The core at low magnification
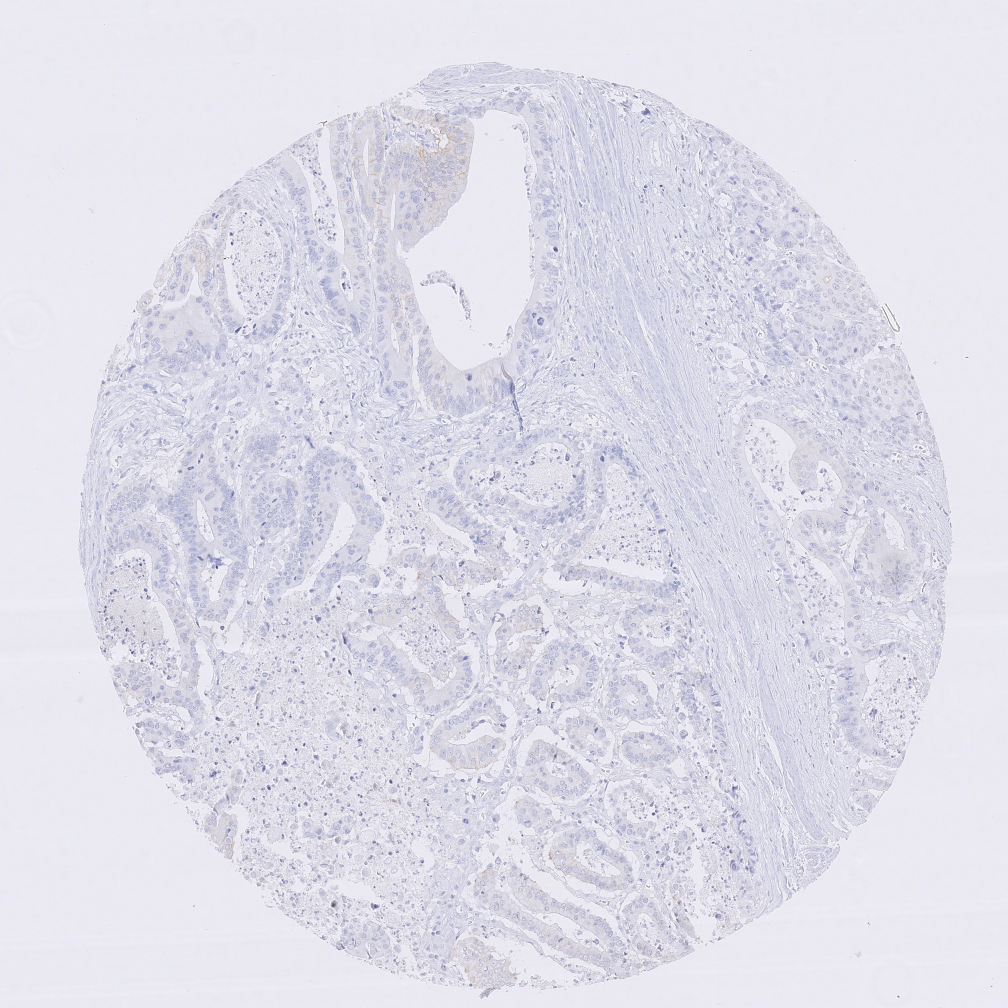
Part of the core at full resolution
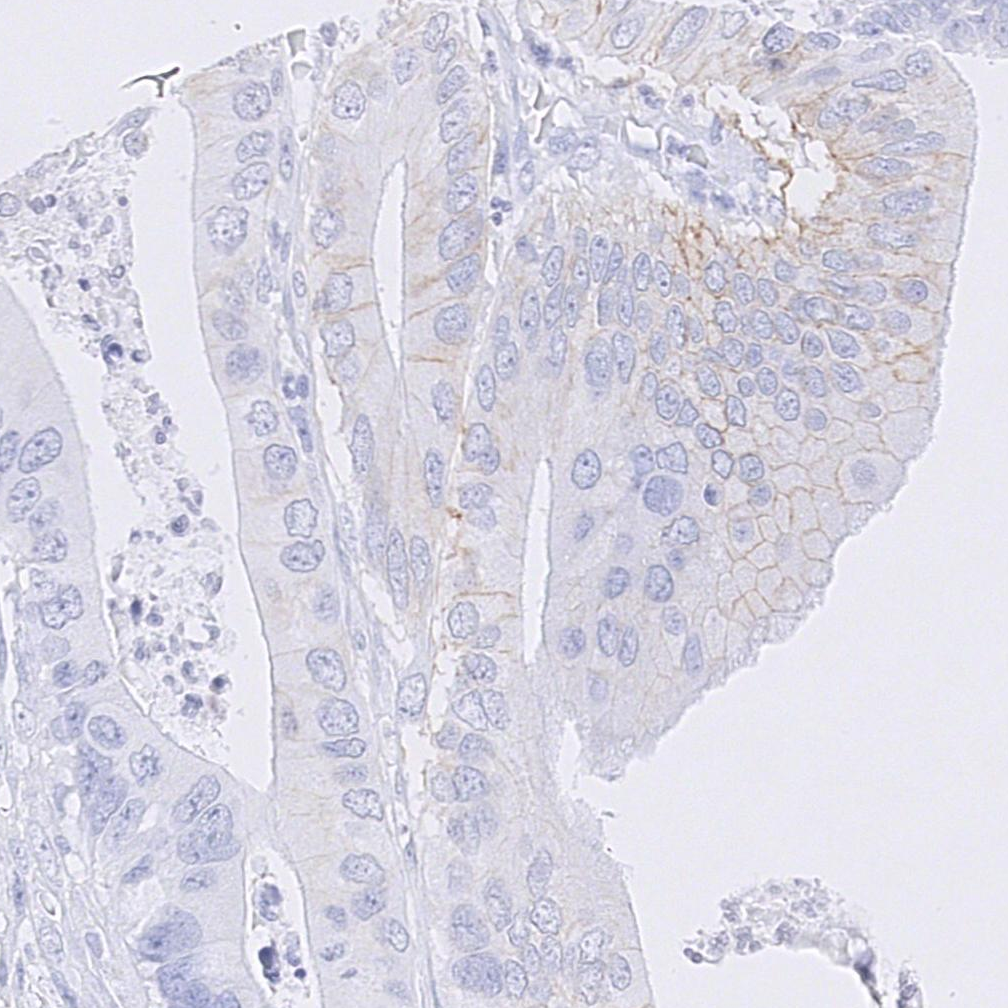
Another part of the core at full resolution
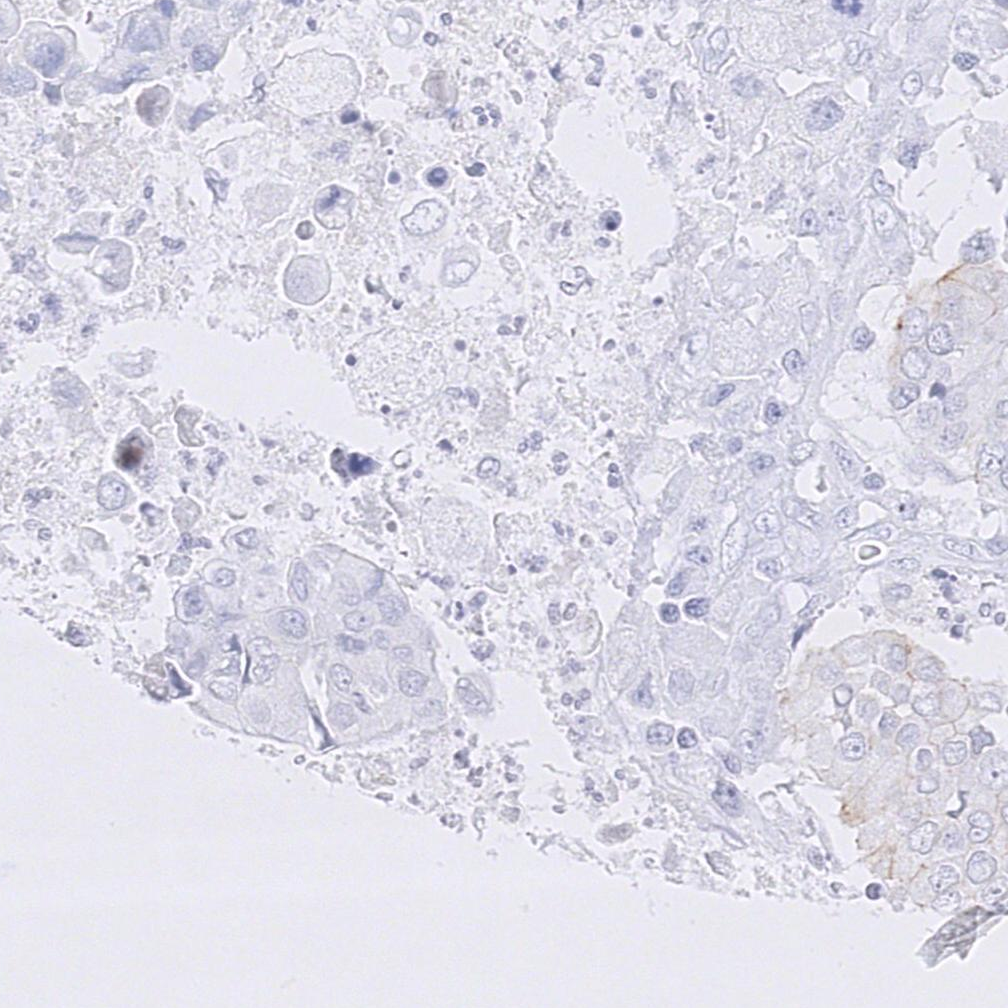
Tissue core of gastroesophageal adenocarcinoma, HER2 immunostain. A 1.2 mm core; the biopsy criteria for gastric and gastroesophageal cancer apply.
HER2 score: 0
Interpretation: negative